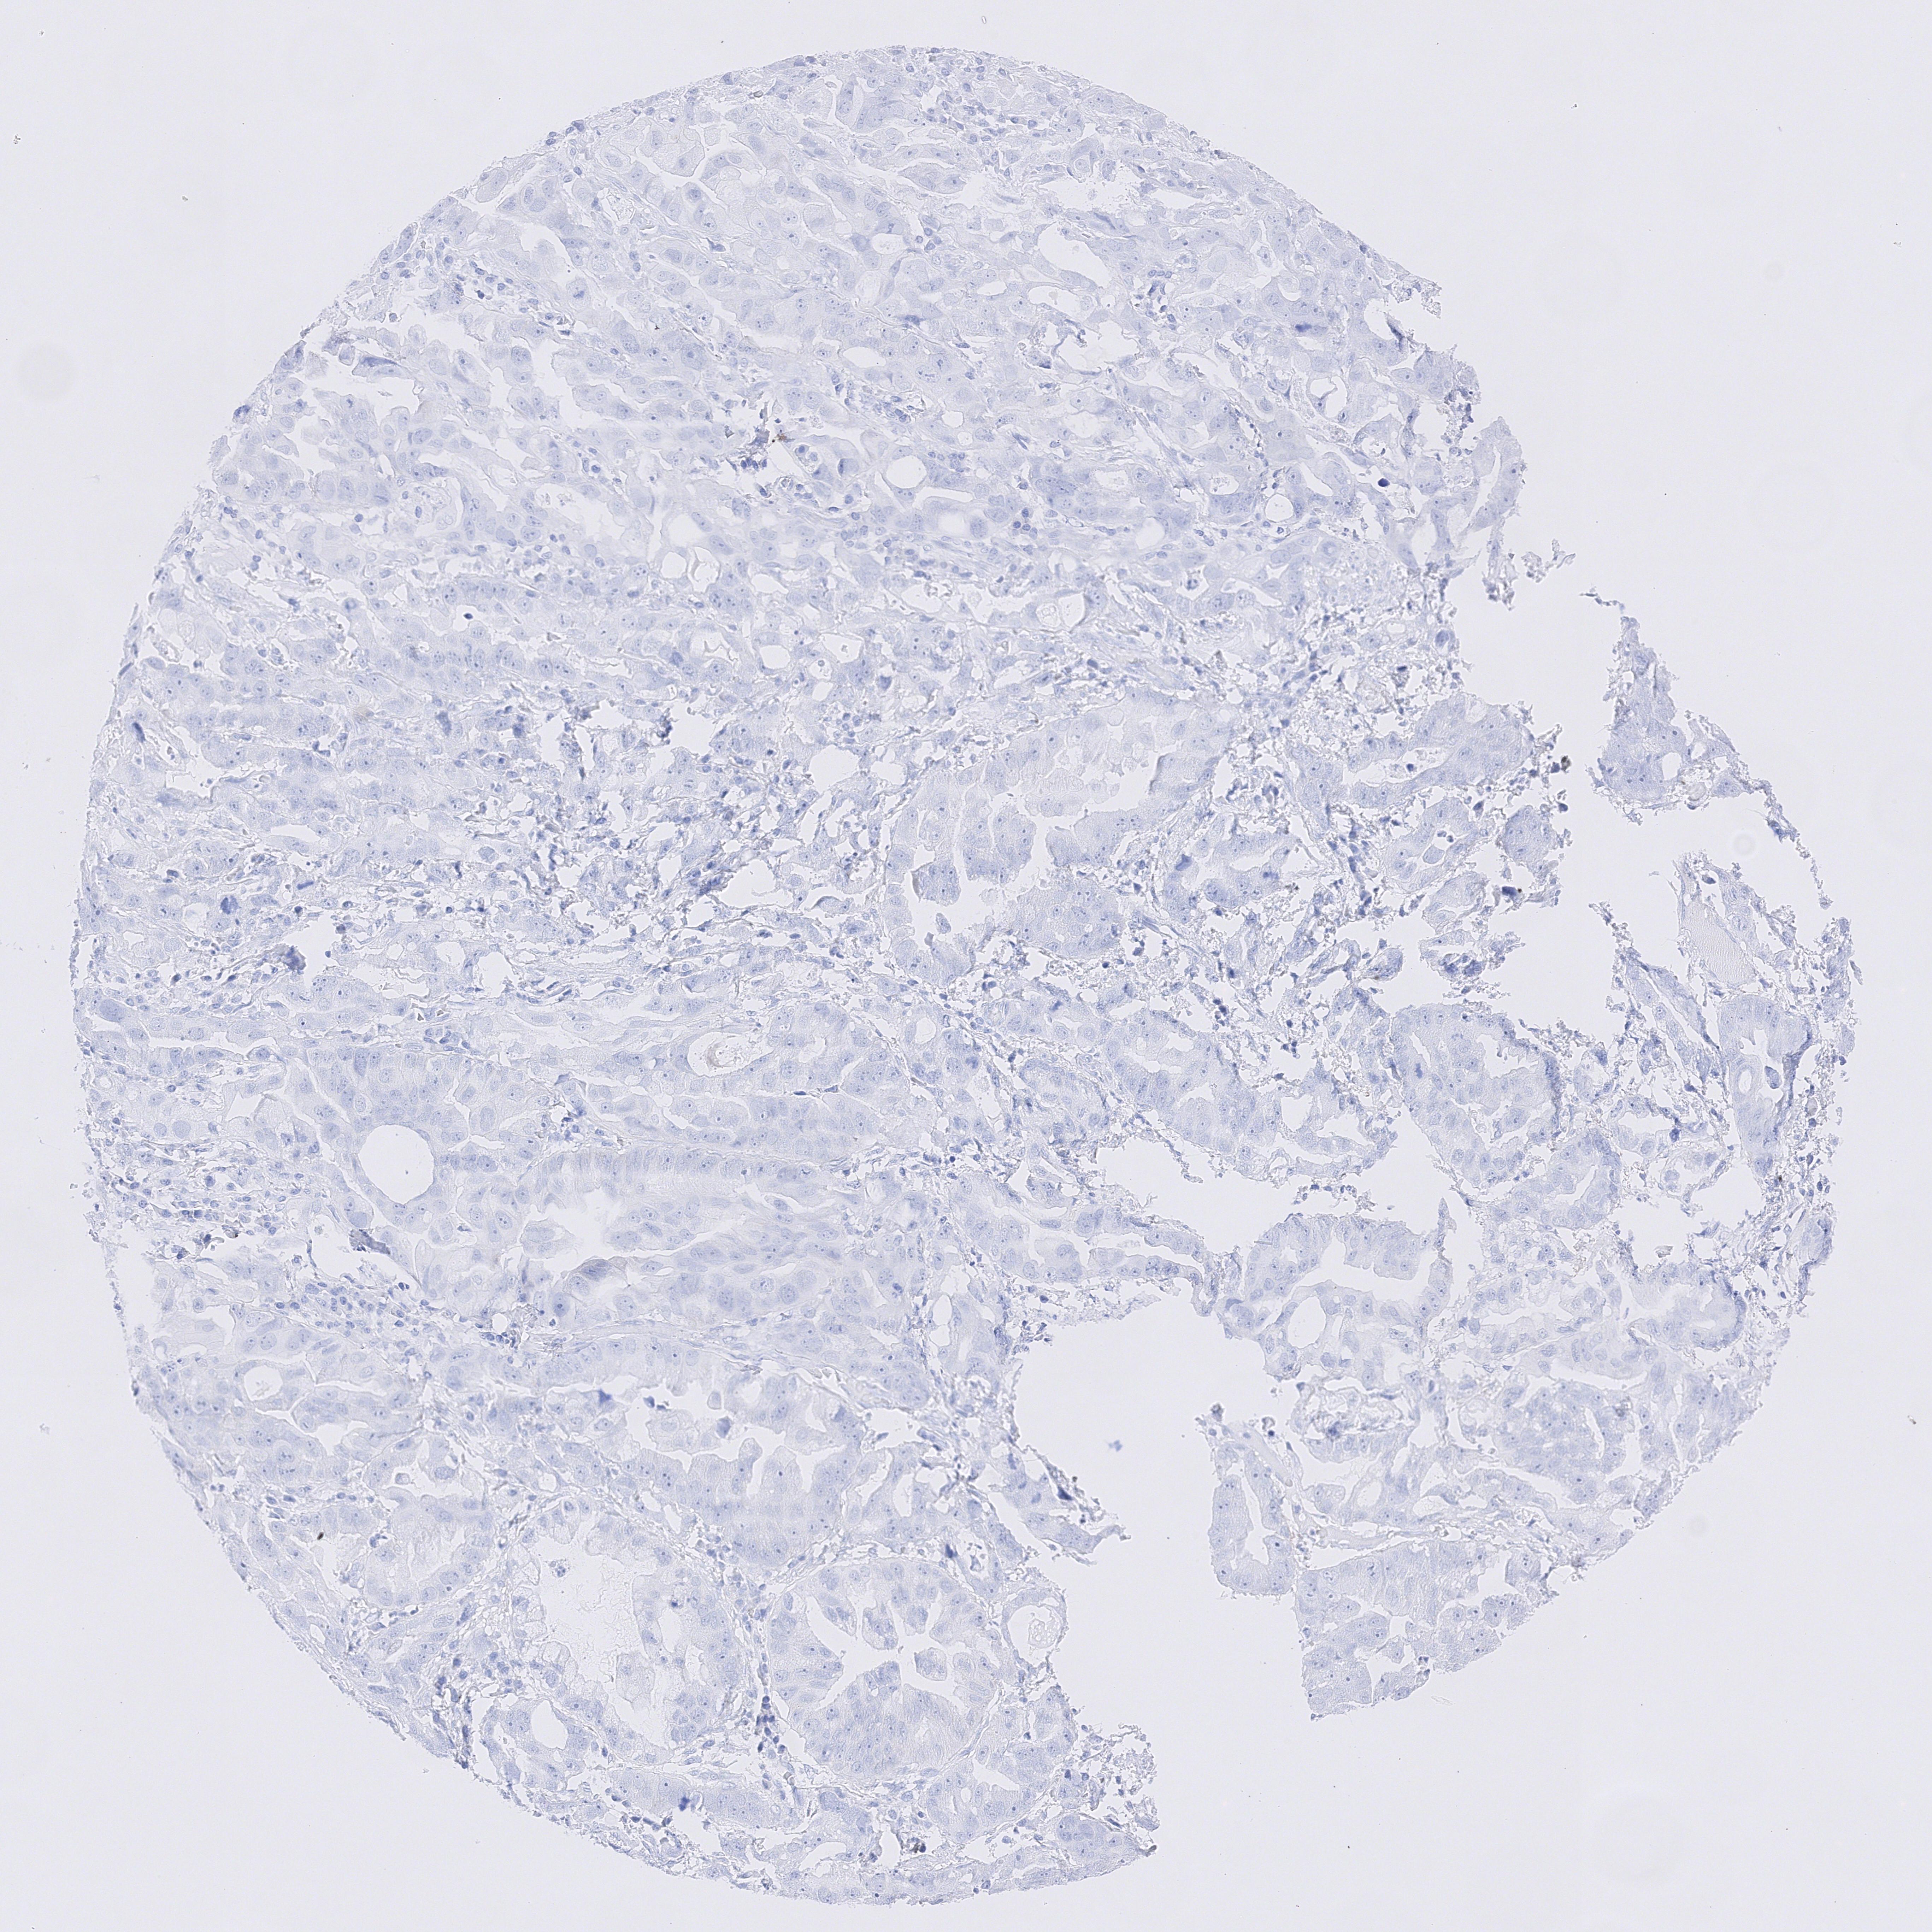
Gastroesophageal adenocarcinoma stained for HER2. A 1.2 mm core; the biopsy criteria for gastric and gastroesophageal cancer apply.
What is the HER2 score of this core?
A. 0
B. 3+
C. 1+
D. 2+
A. 0